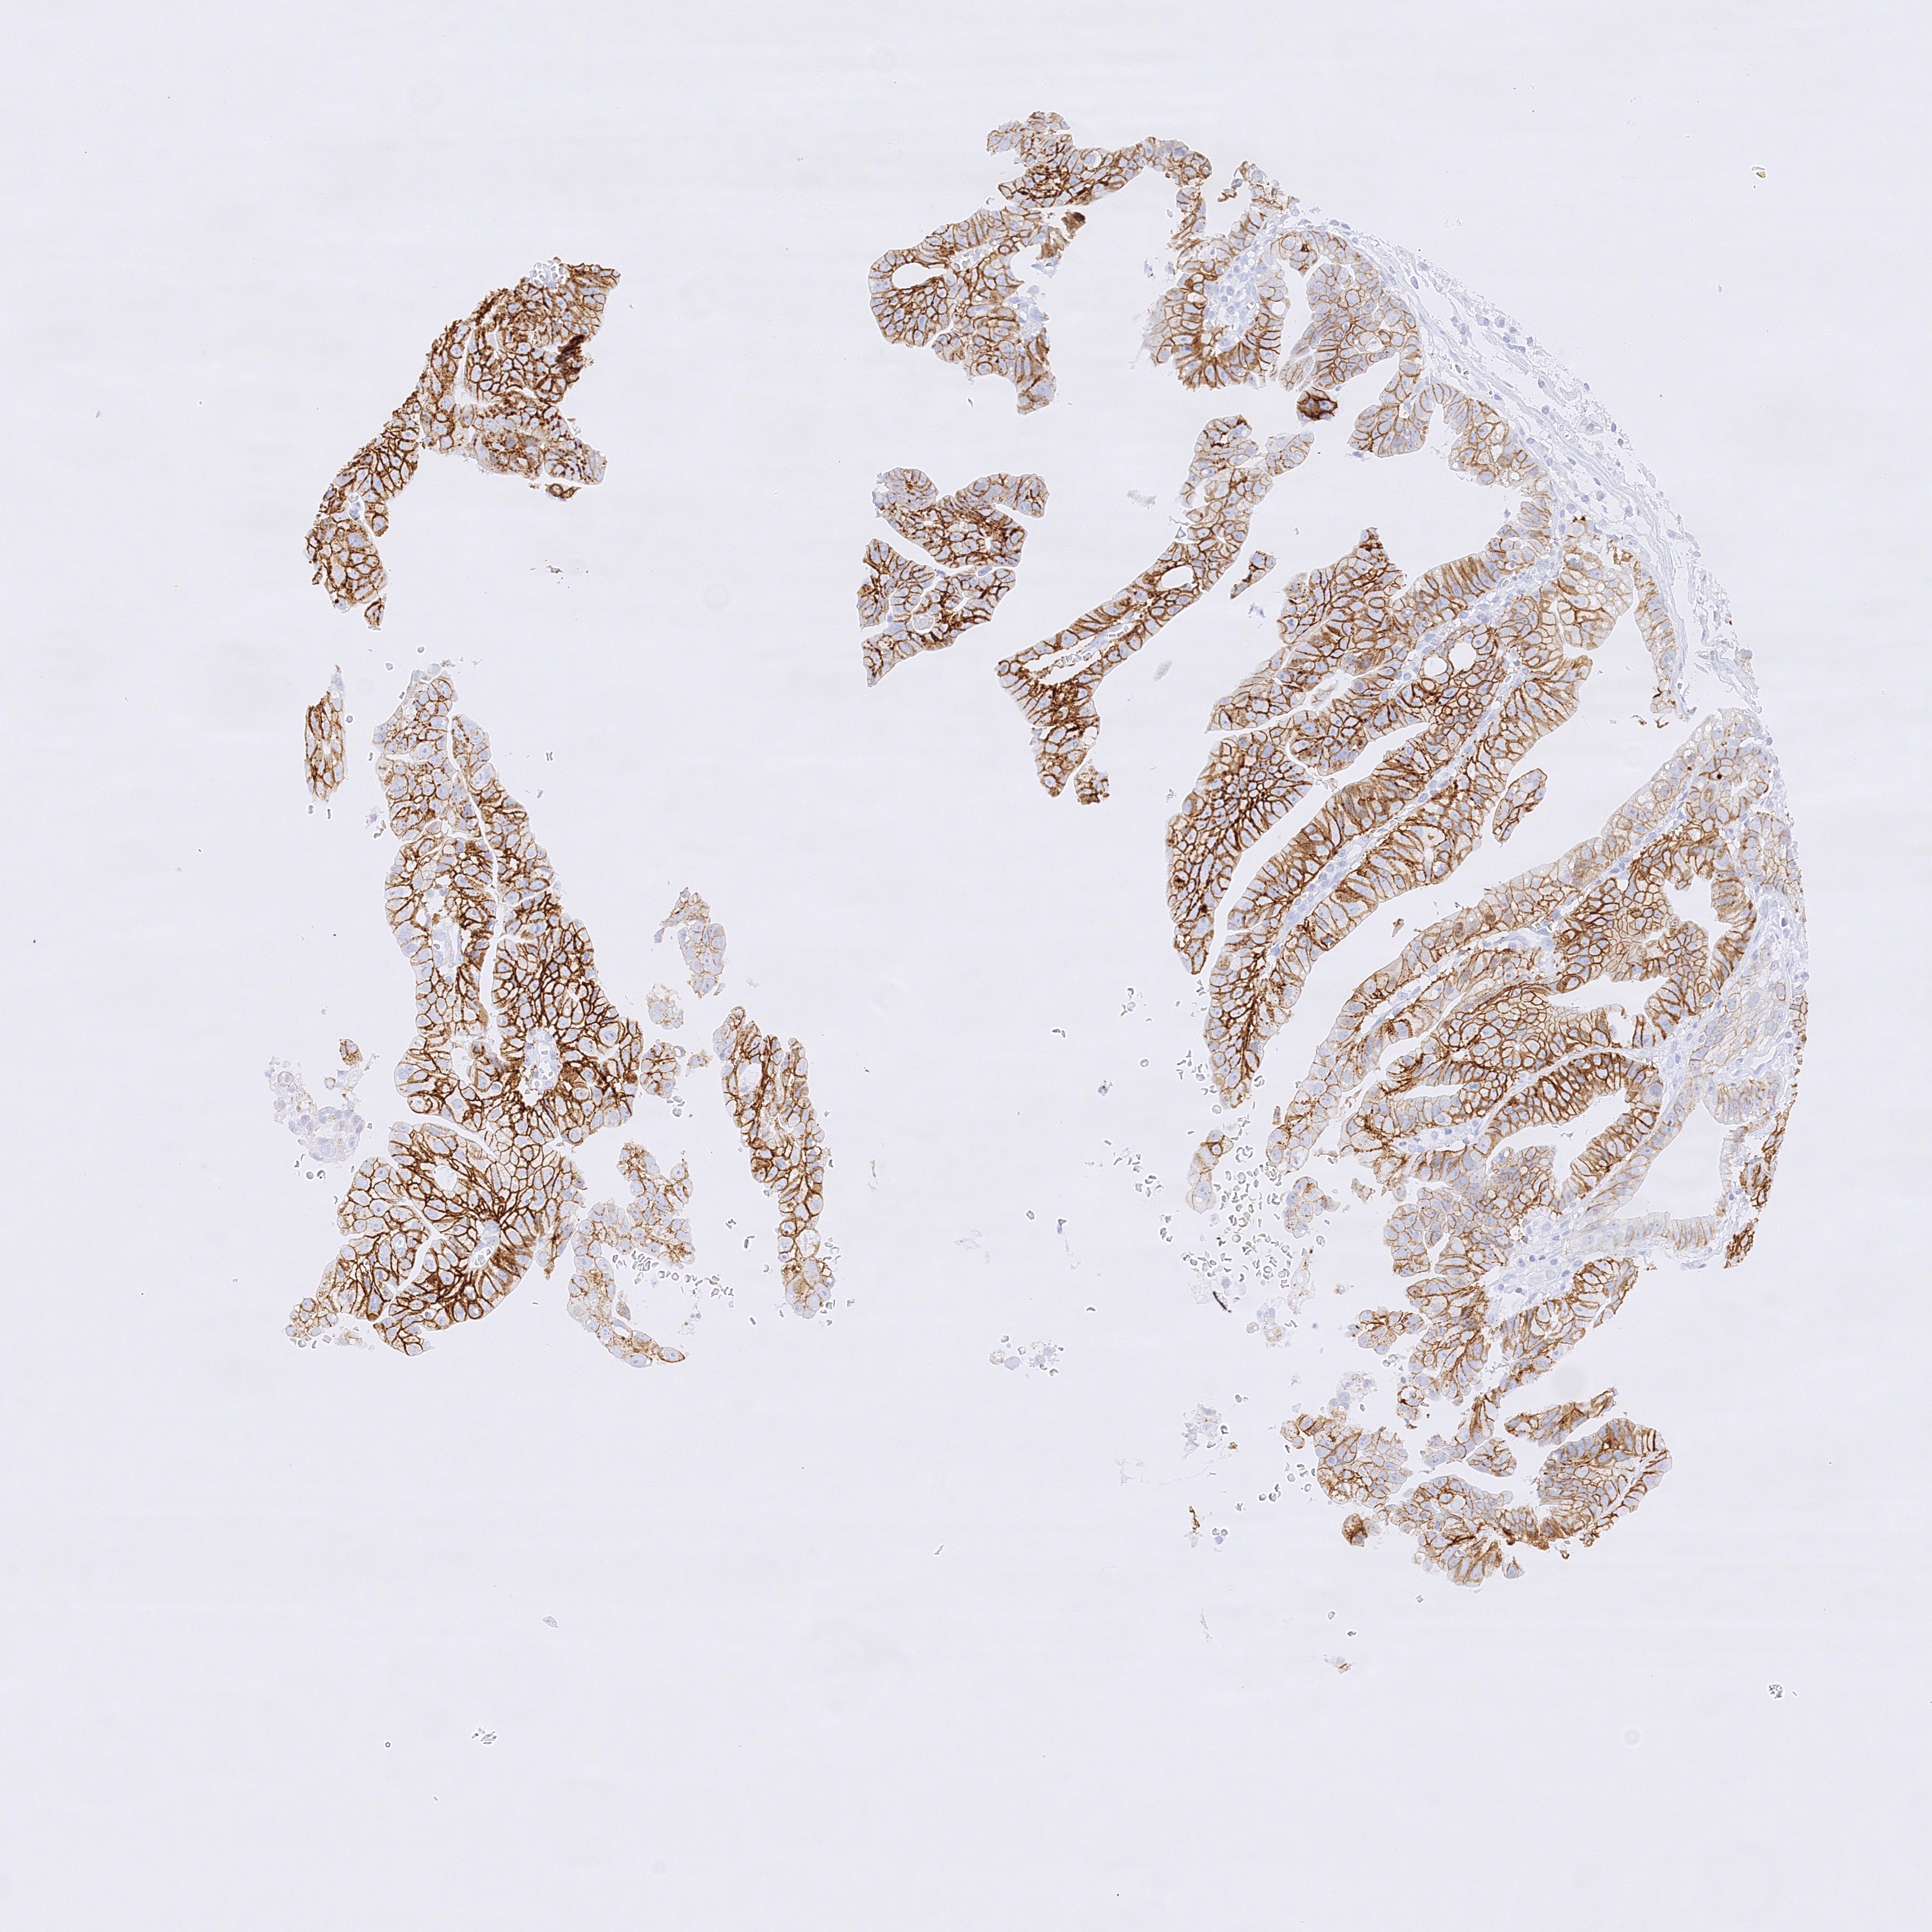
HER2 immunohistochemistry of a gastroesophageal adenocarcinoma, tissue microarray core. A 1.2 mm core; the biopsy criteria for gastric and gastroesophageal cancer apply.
IHC score: 3+
Interpretation: positive